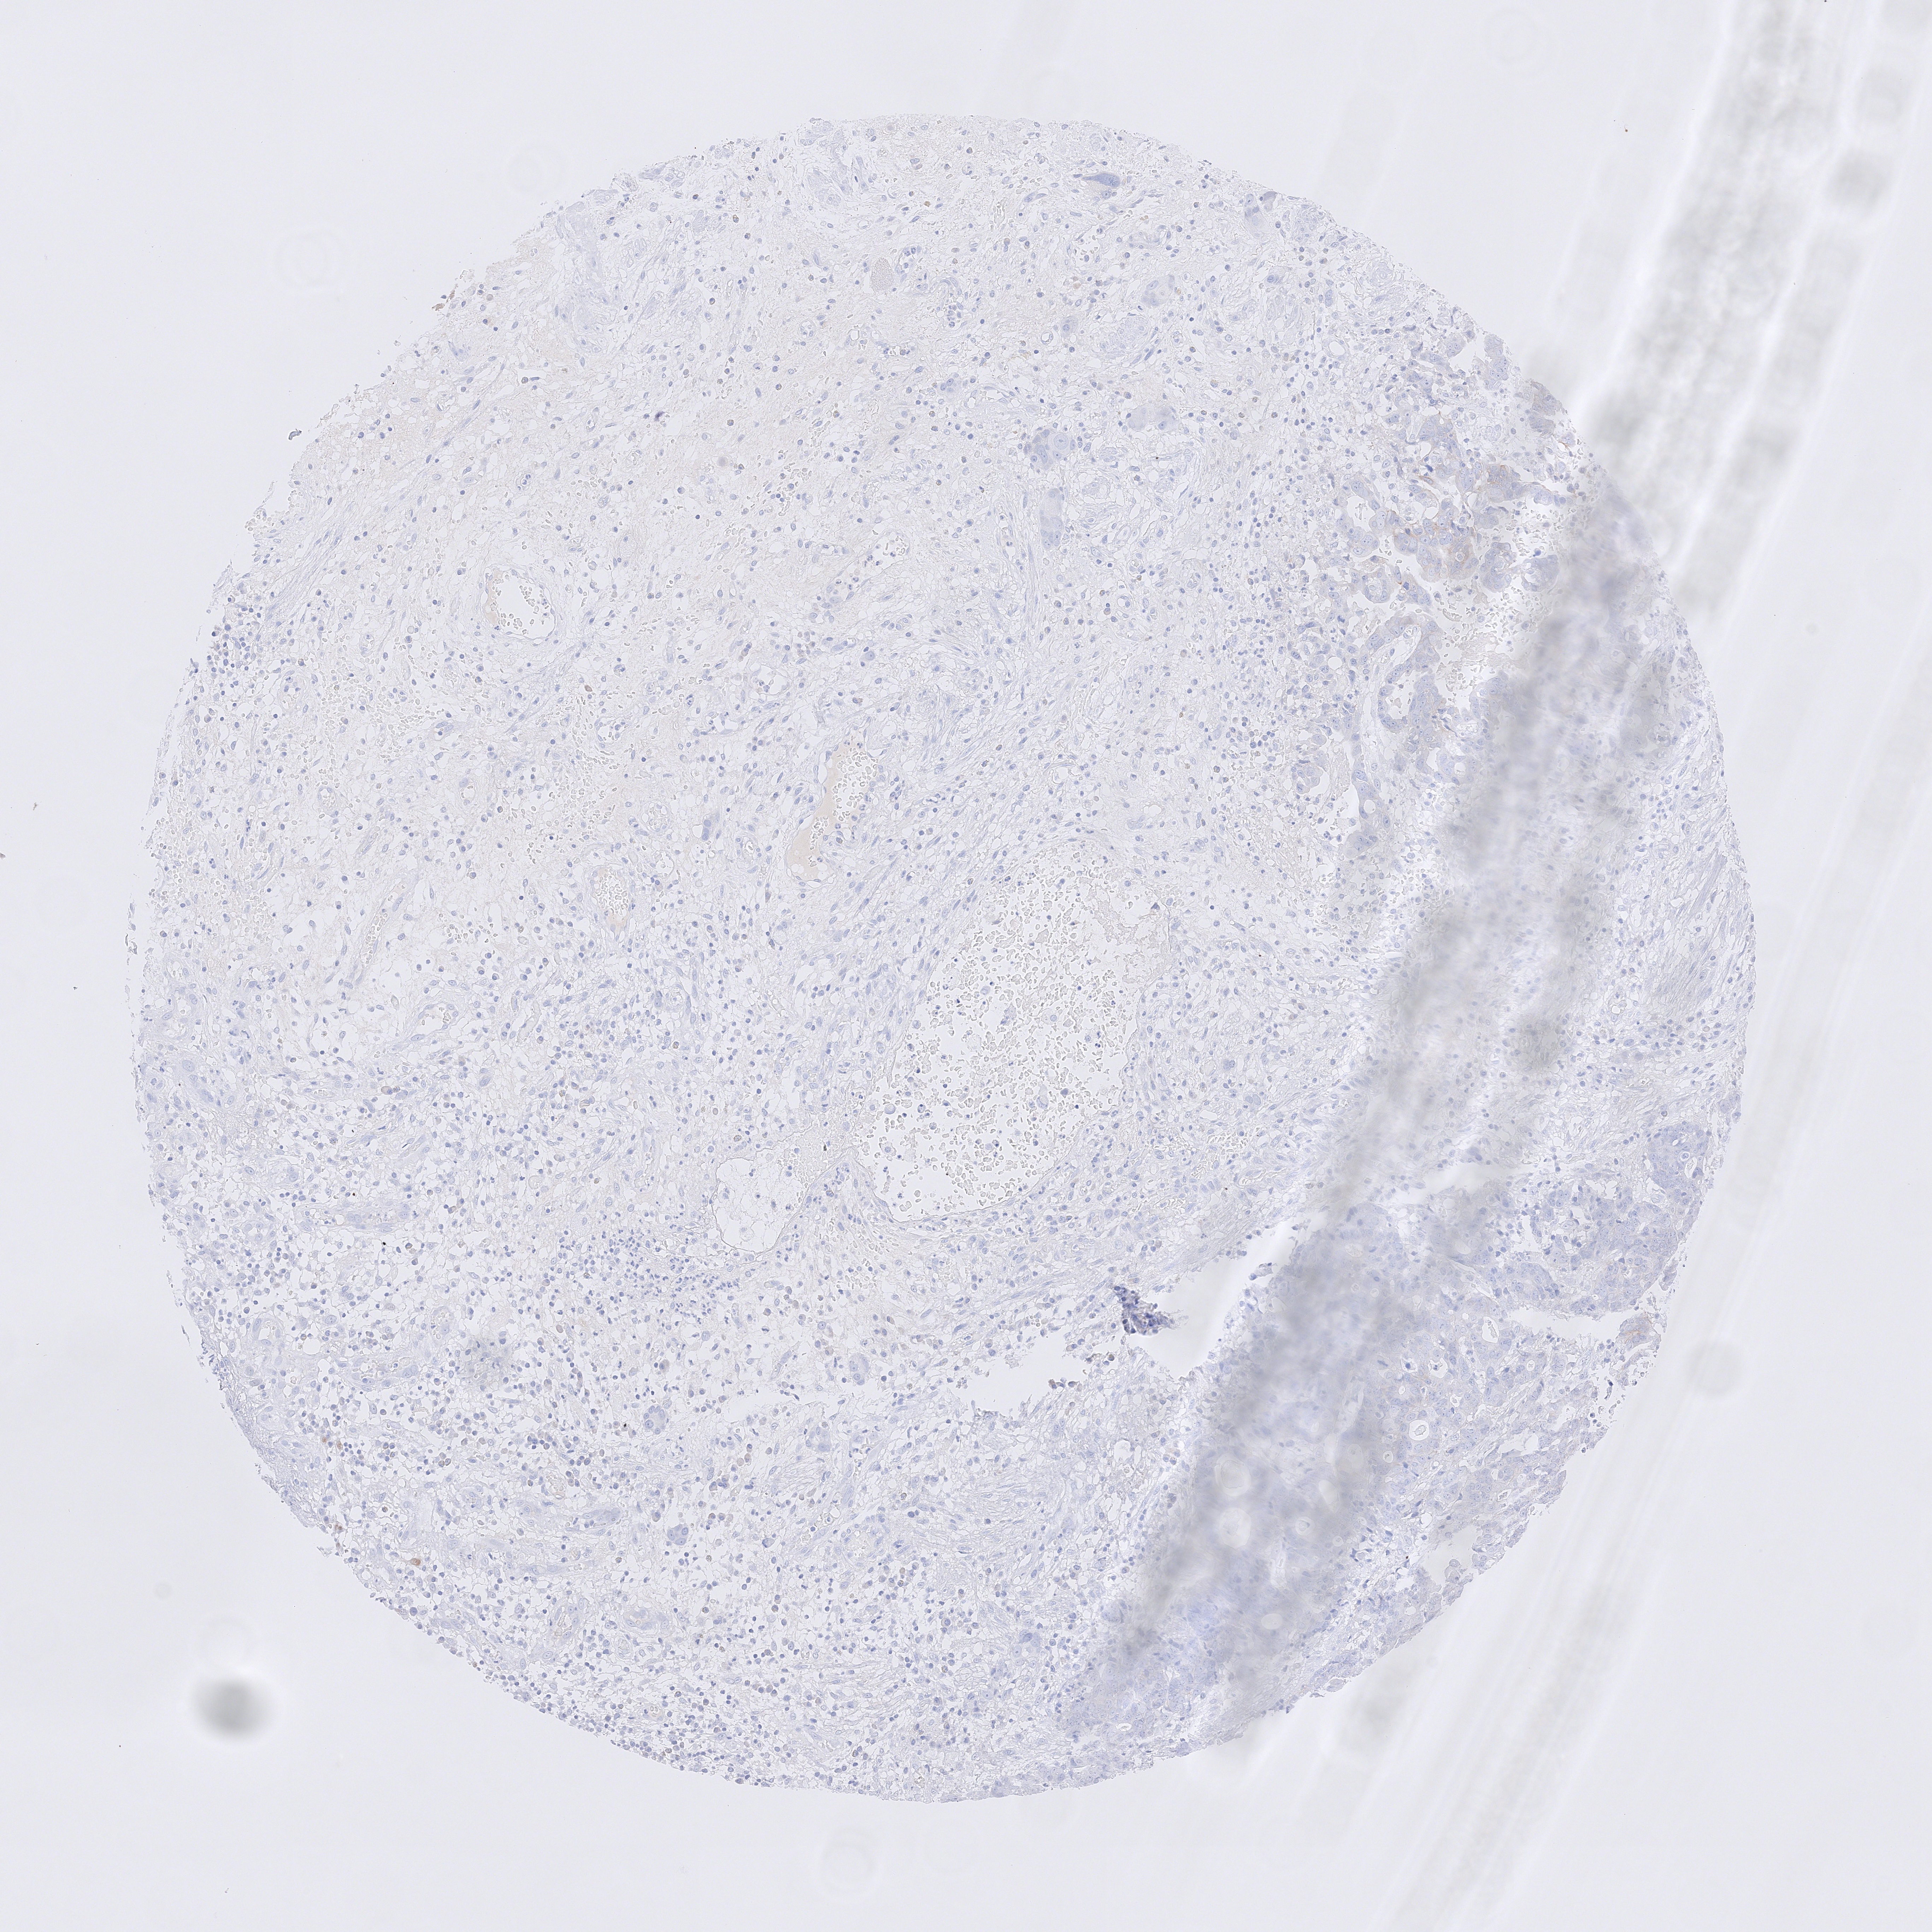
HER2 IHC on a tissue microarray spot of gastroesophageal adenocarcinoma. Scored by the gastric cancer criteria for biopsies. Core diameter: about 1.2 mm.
HER2 status: negative.